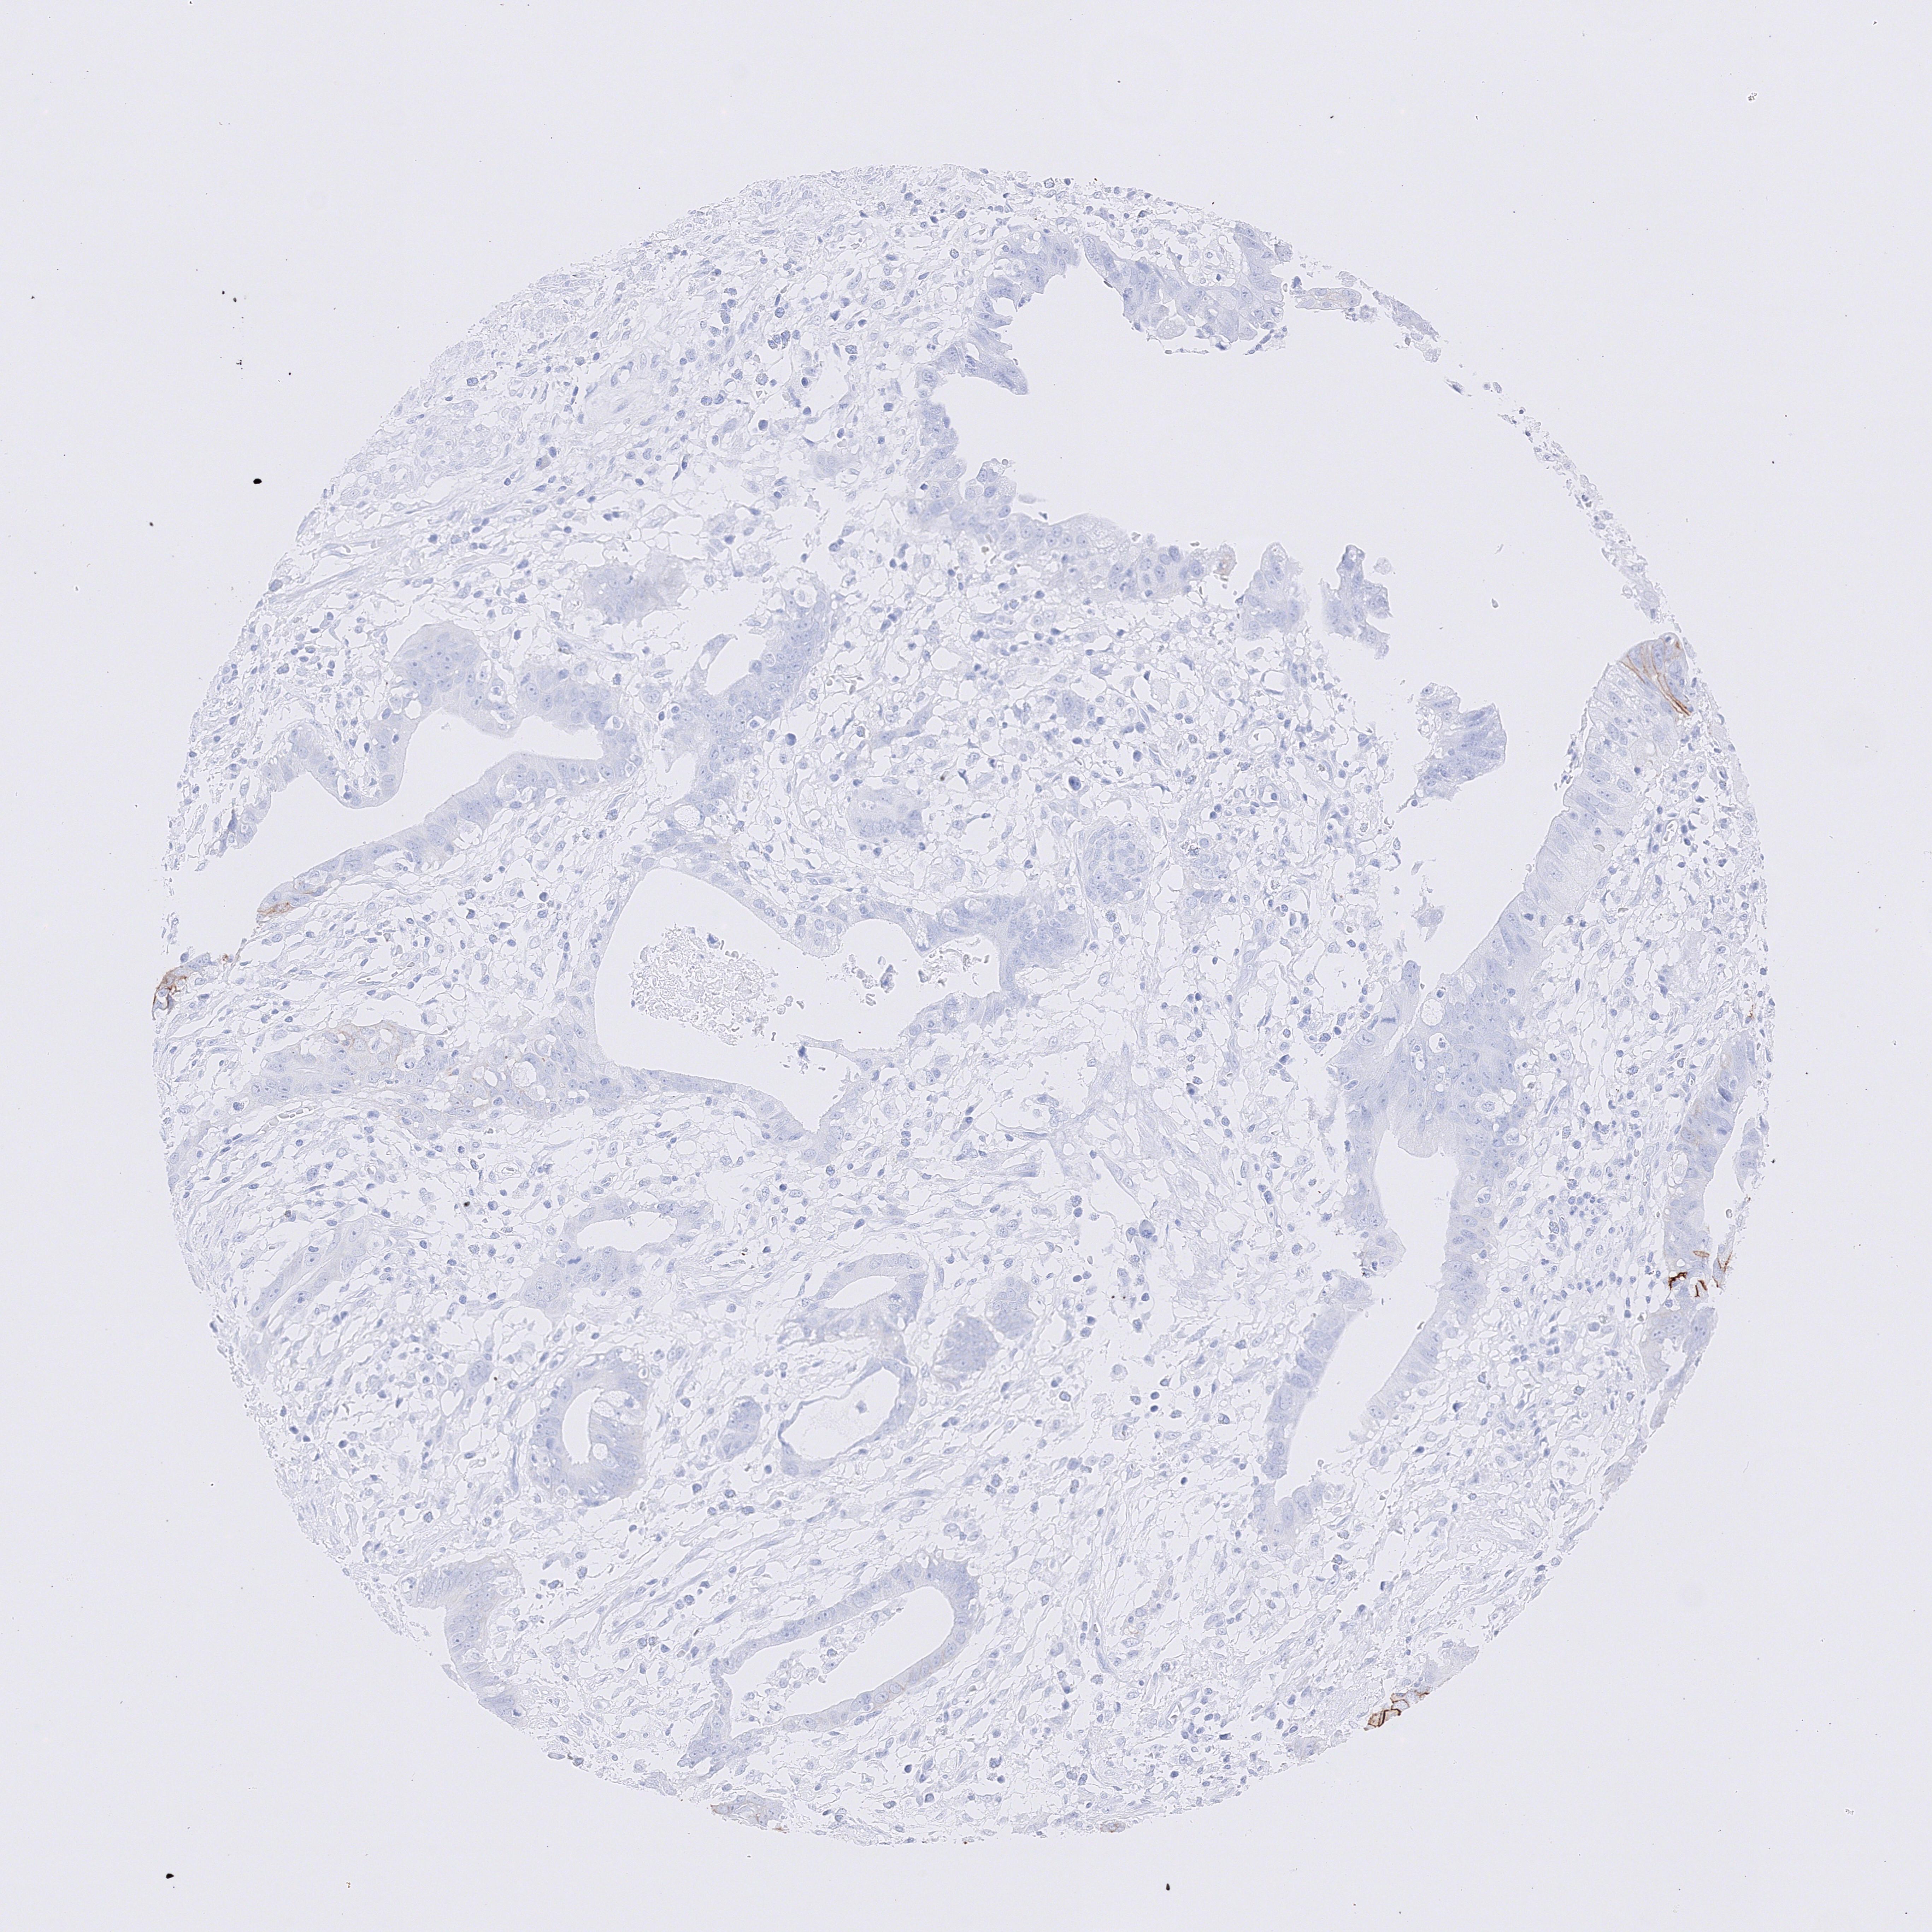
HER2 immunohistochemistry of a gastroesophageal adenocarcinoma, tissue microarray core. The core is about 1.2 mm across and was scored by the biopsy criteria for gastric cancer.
HER2 IHC score: 1+
Interpretation: negative